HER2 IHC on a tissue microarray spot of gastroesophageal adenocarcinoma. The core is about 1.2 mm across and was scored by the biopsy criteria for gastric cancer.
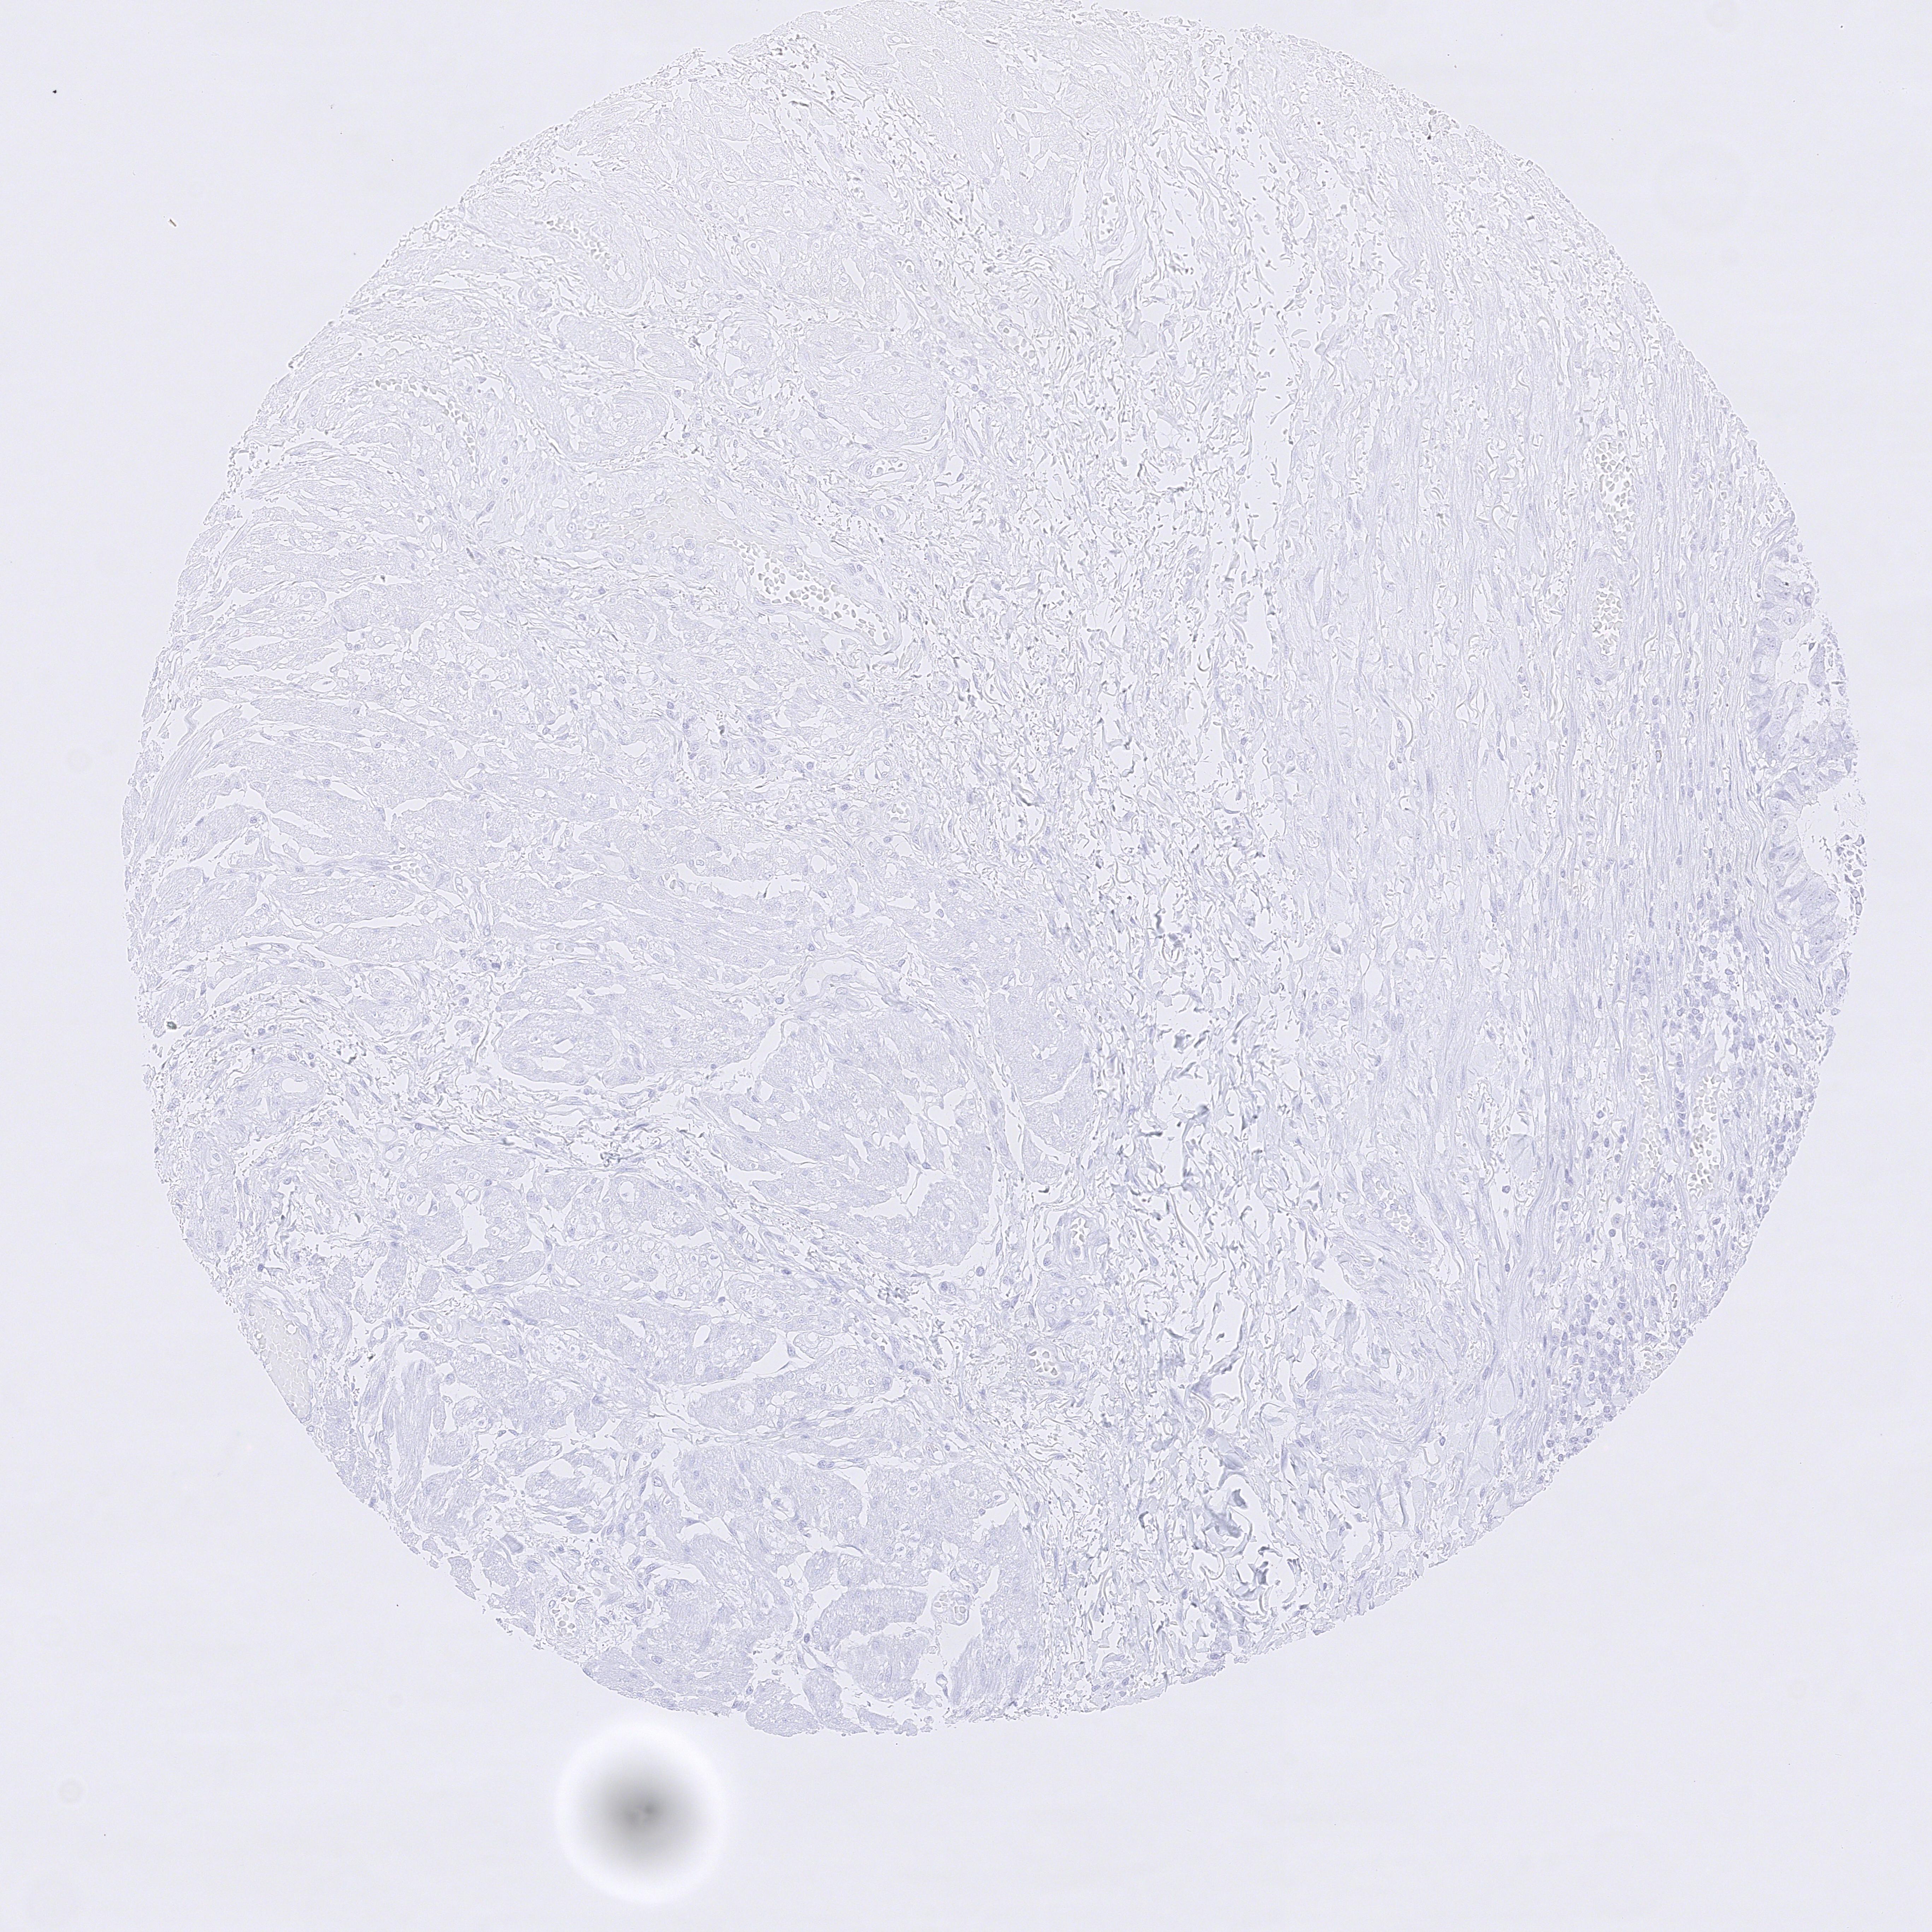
{"her2_score": "0", "interpretation": "negative"}